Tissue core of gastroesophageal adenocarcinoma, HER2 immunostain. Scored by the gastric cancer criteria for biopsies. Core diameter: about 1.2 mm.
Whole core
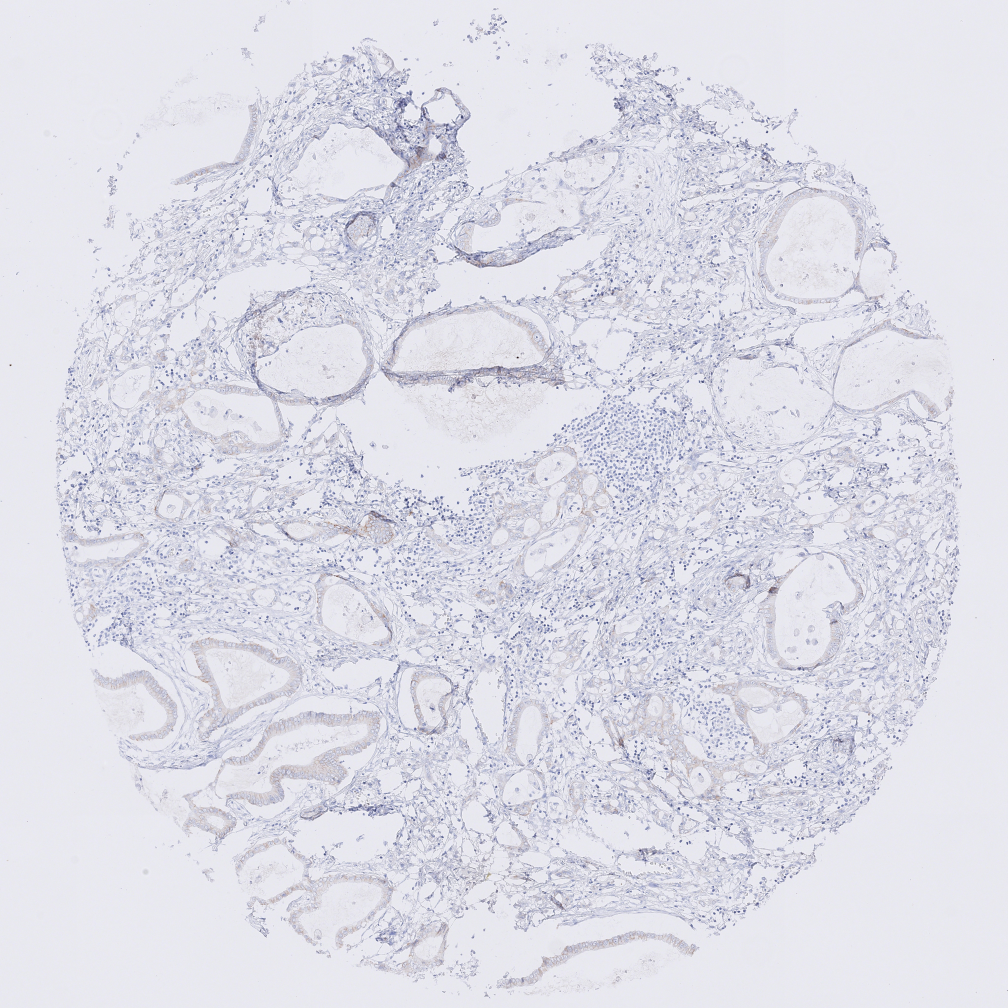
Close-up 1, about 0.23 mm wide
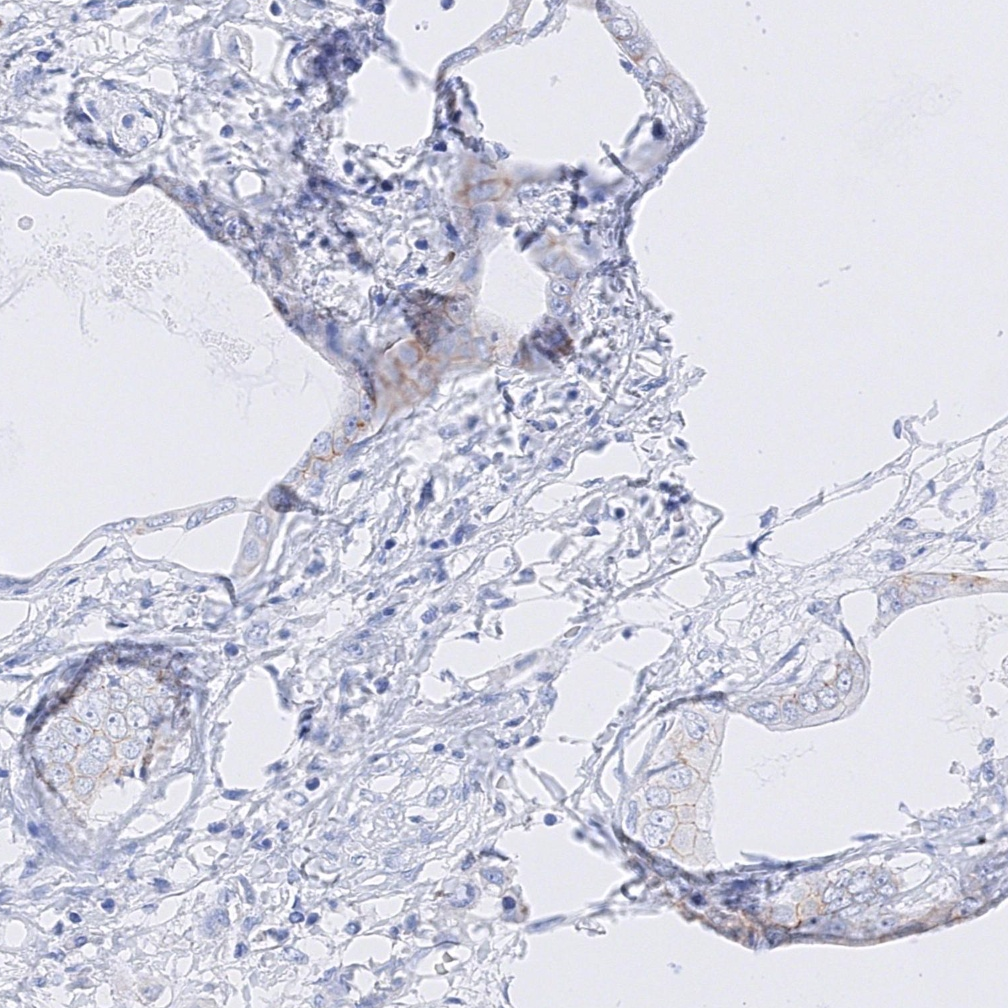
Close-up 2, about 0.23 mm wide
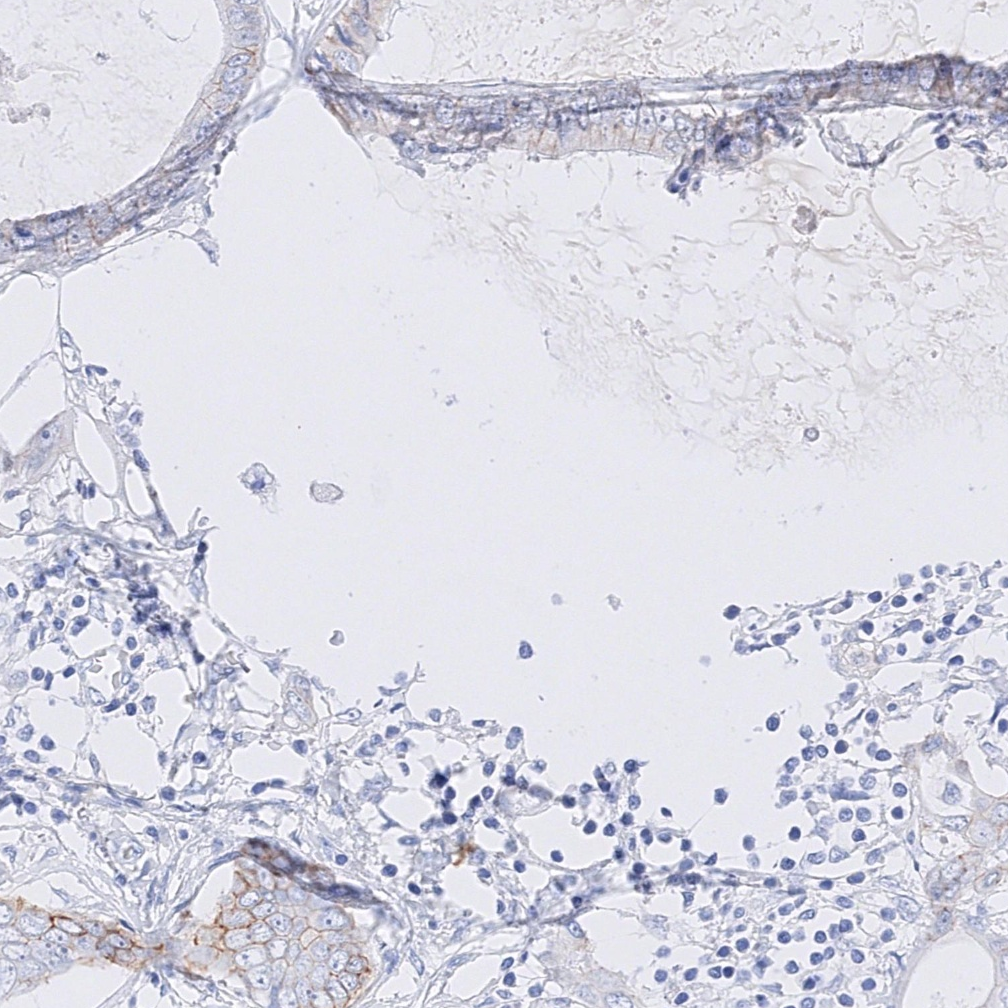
HER2 status: negative.